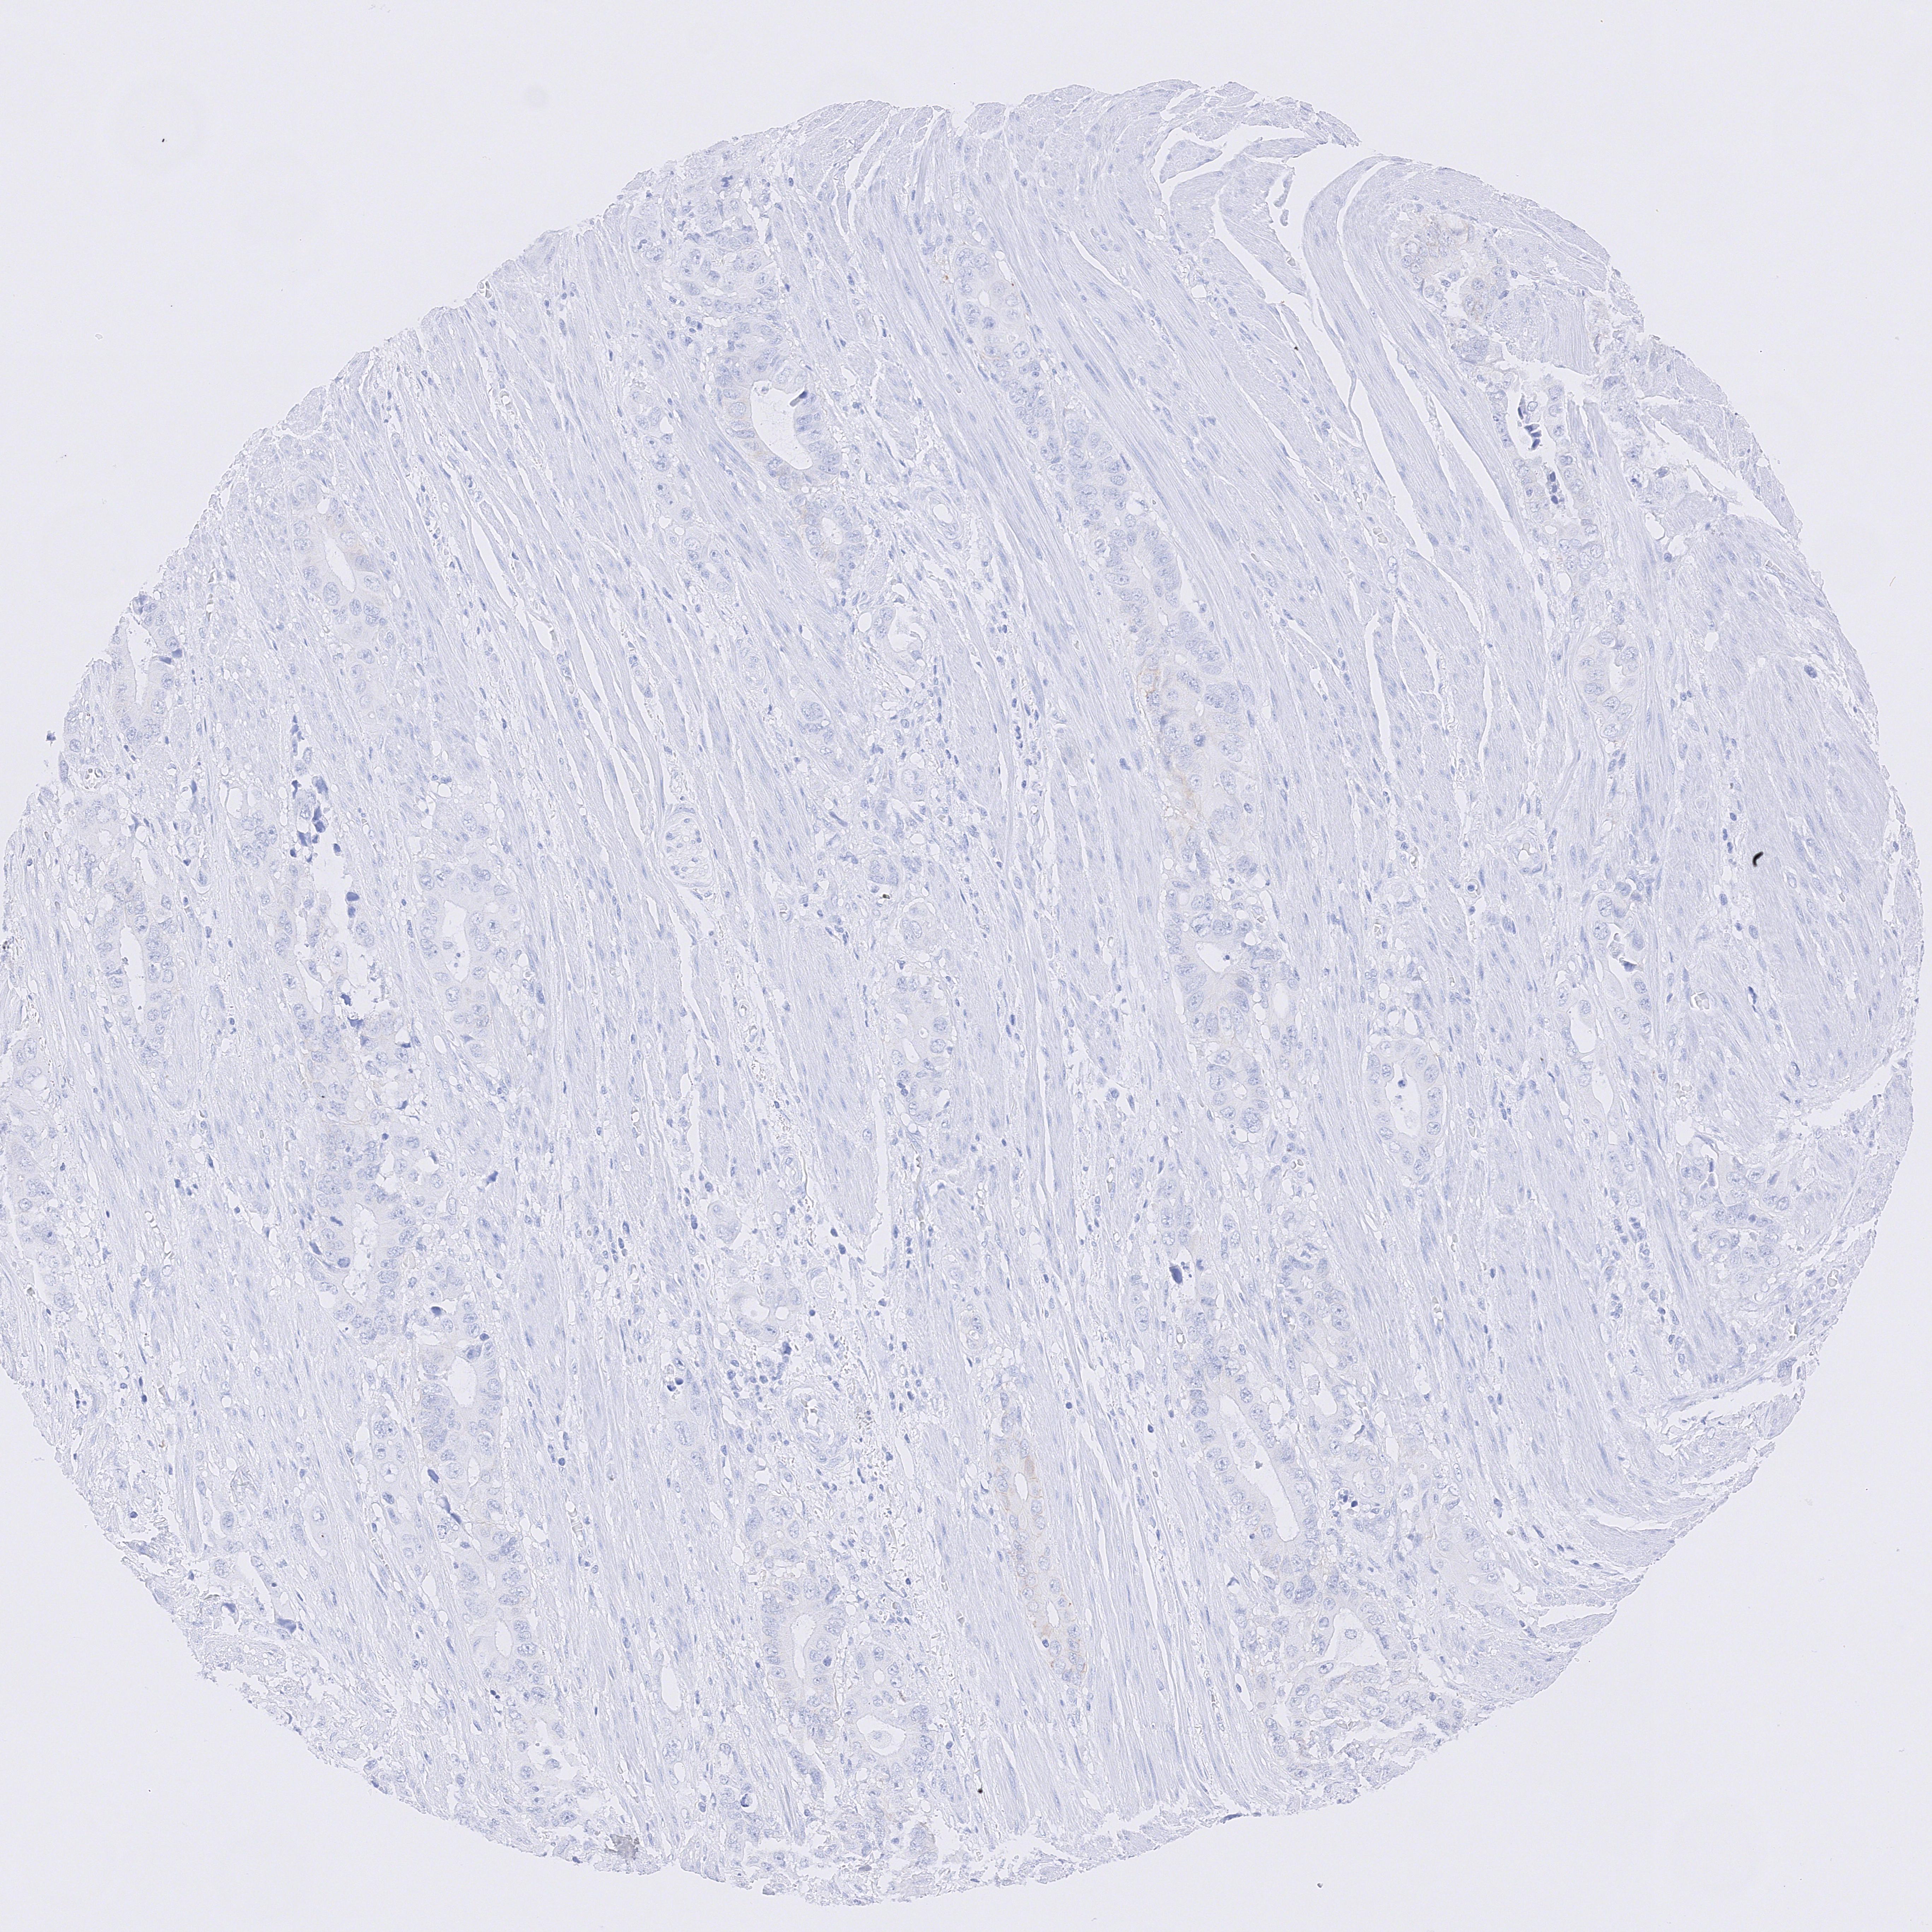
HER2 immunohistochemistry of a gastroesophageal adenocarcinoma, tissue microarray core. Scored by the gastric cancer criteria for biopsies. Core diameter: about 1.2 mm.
IHC score: 0
Interpretation: negative